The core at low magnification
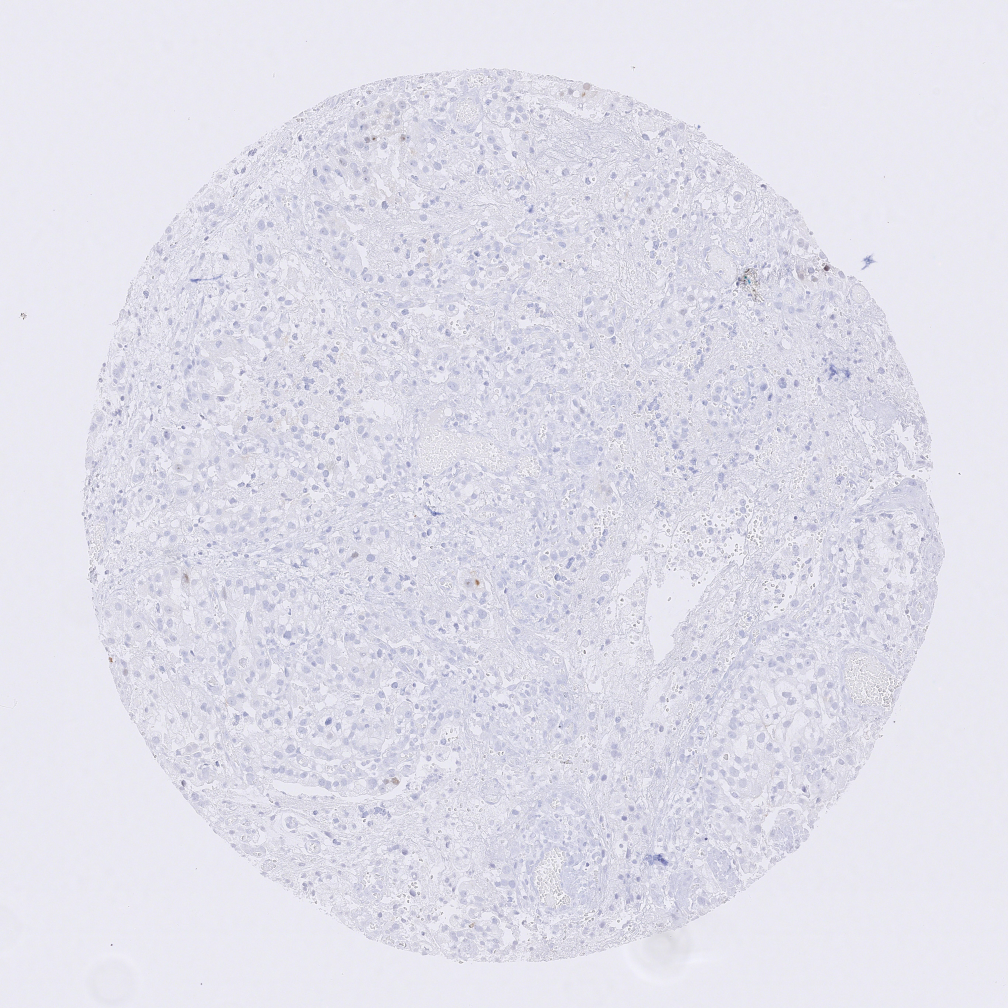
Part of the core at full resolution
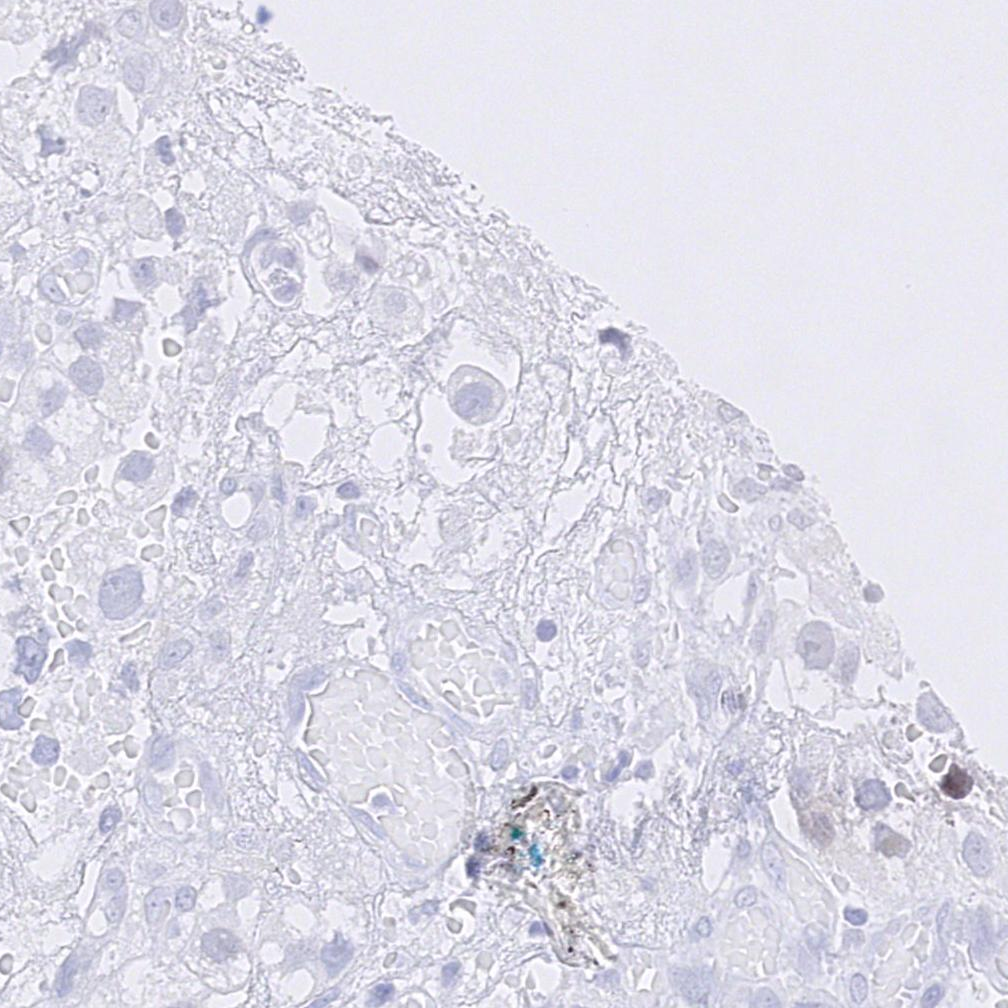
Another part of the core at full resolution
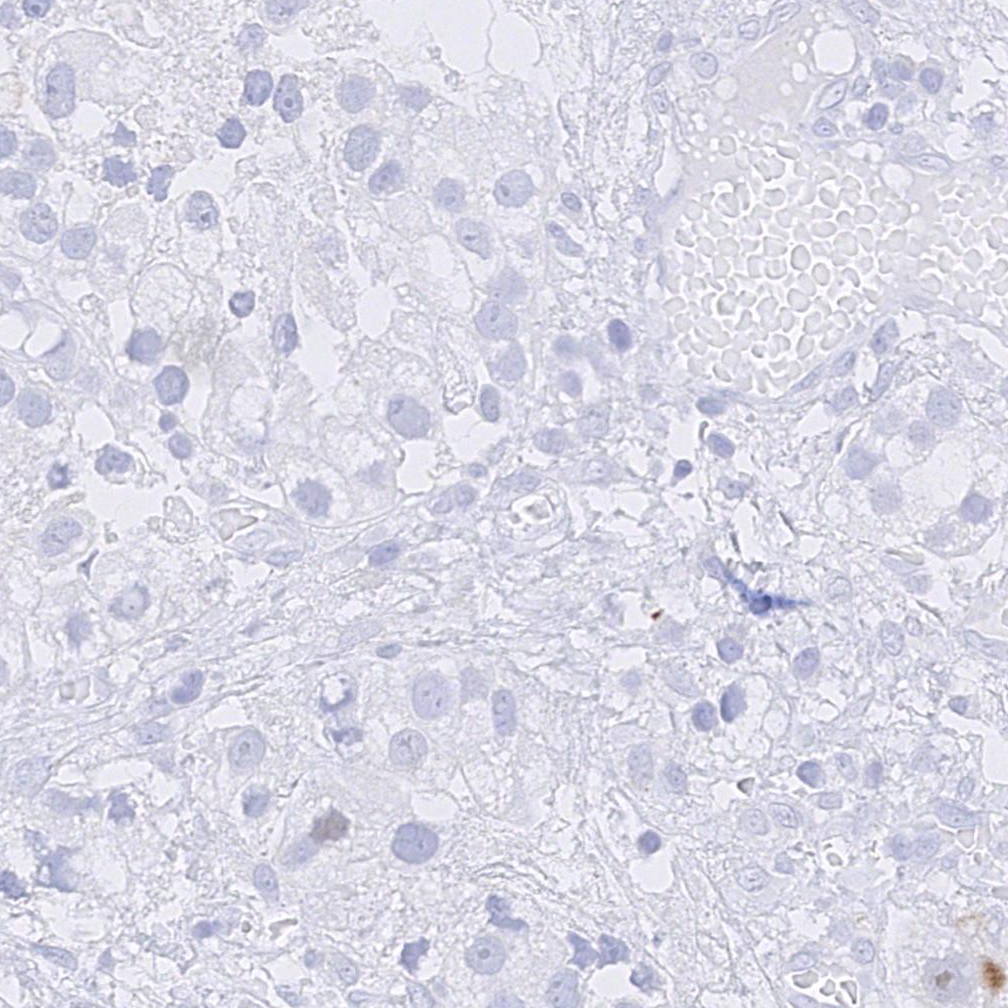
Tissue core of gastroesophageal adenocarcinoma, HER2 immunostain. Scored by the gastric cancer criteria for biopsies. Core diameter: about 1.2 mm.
{"her2_score": "0", "interpretation": "negative"}